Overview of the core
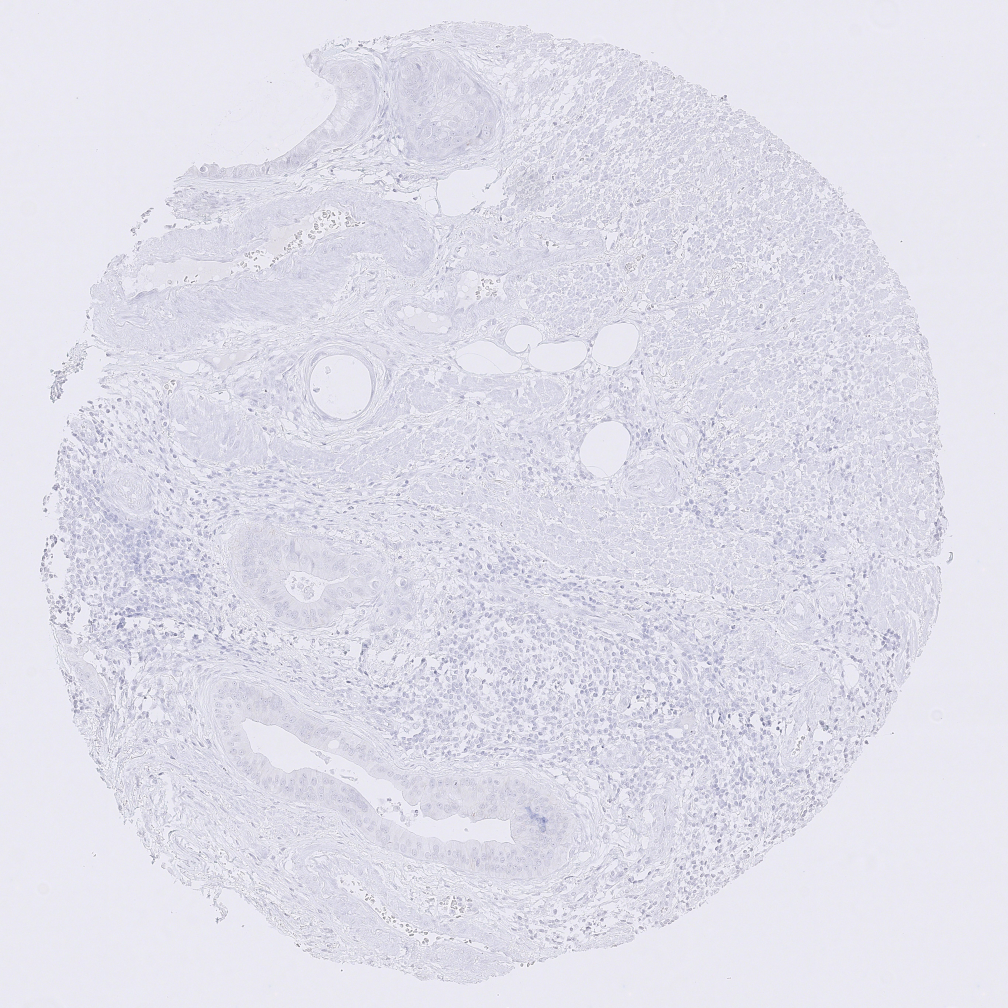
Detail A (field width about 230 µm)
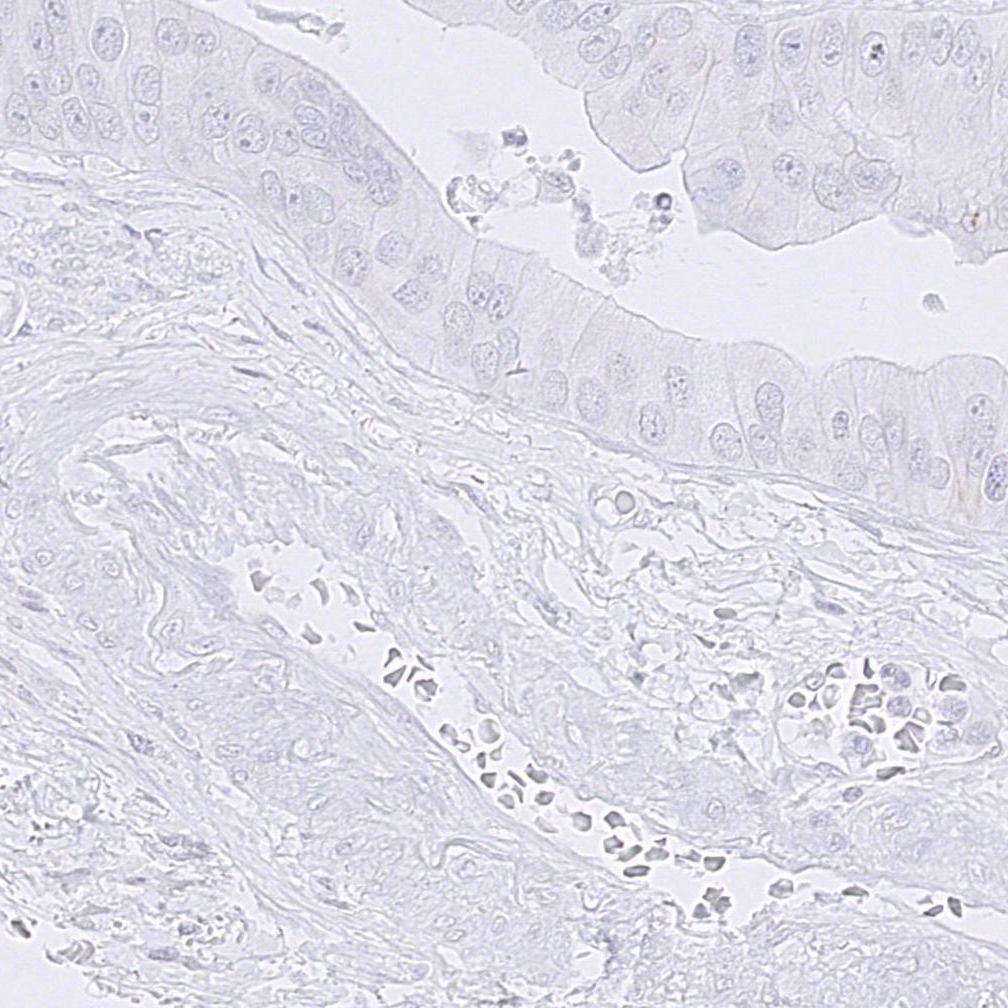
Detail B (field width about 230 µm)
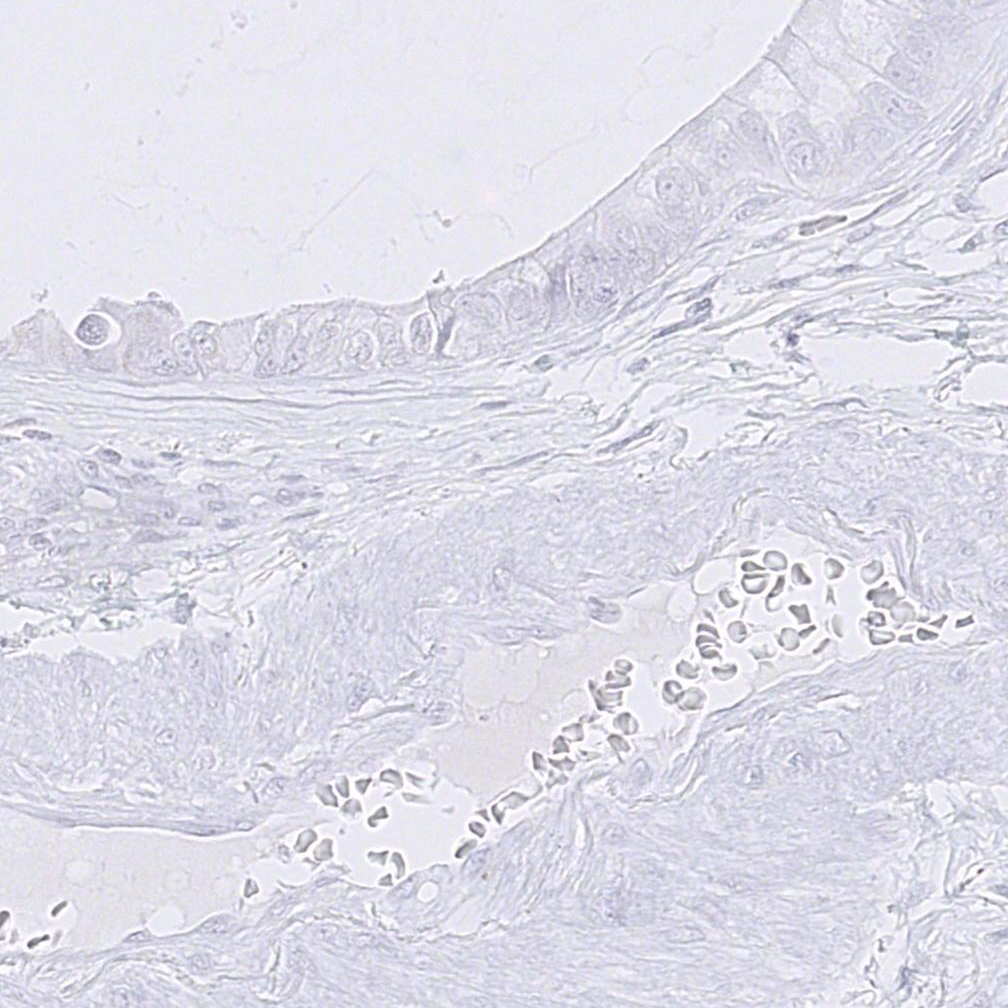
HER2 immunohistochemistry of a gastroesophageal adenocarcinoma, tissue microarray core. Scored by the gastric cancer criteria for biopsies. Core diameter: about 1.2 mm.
HER2 IHC score 0, defined as no group of 5 or more tumor cells with membrane staining. The result is negative.